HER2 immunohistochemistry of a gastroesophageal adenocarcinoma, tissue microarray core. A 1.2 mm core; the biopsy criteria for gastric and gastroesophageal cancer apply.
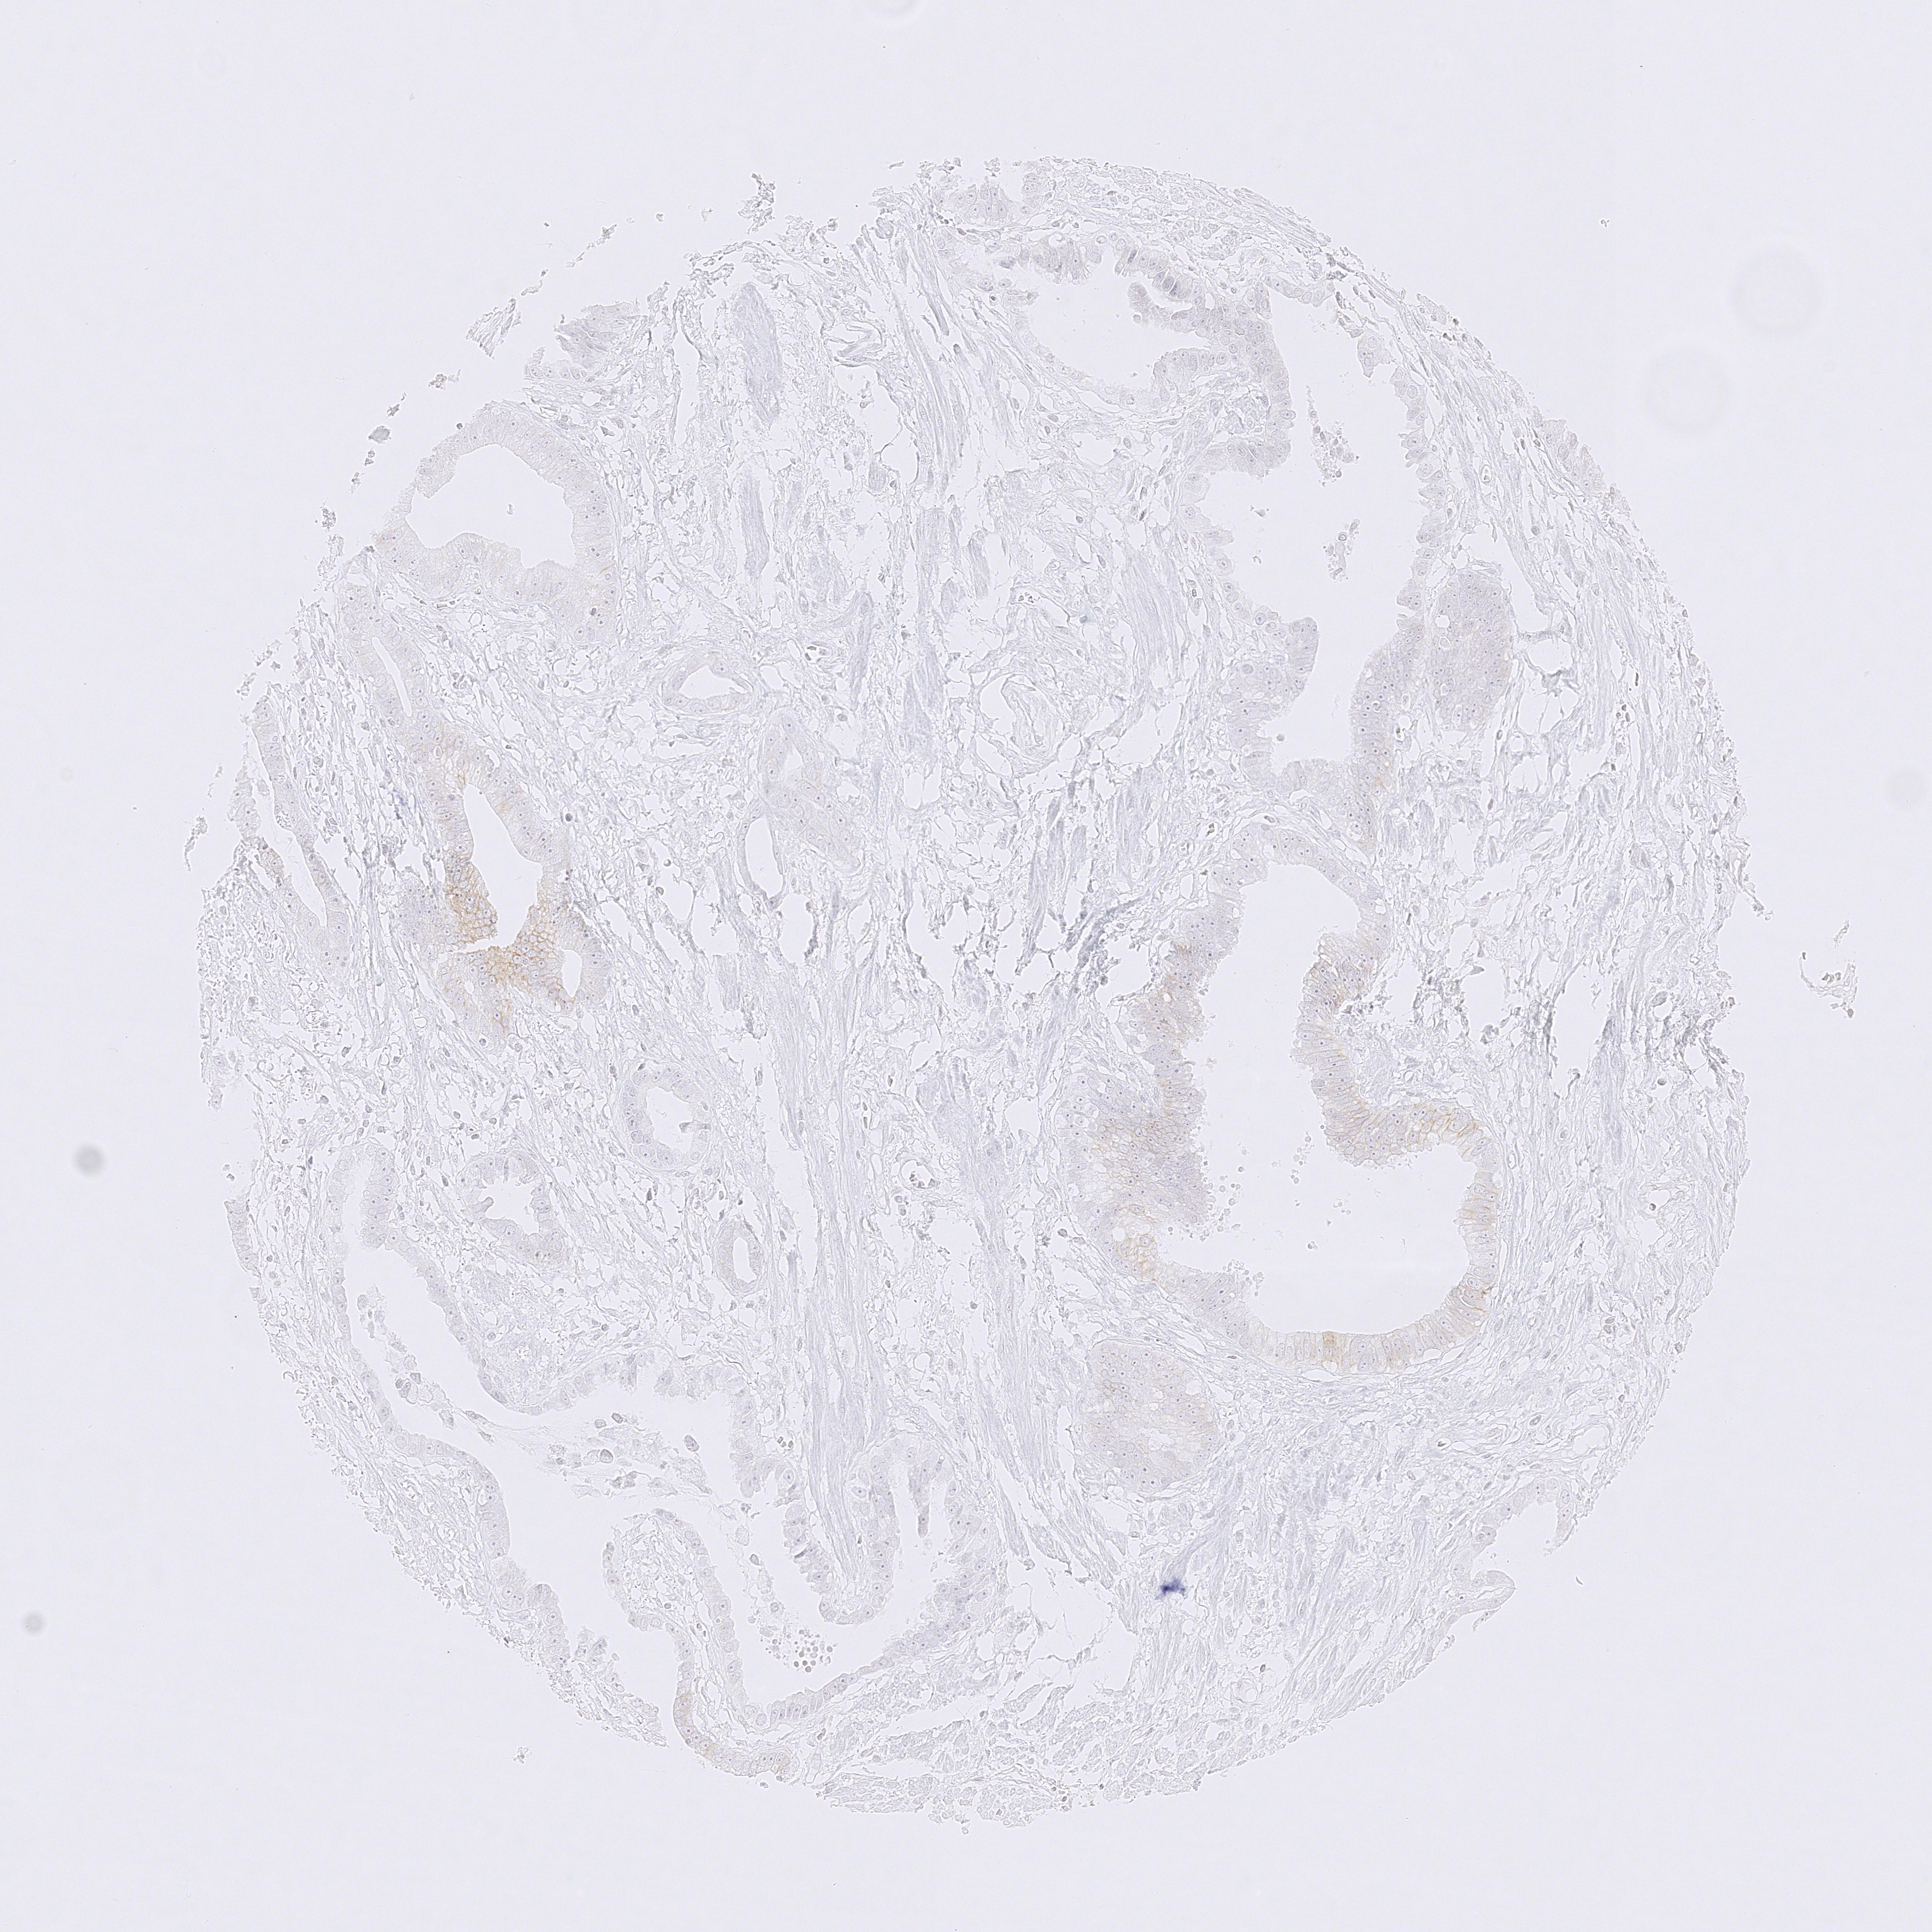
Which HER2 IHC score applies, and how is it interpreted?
IHC score 0, negative.